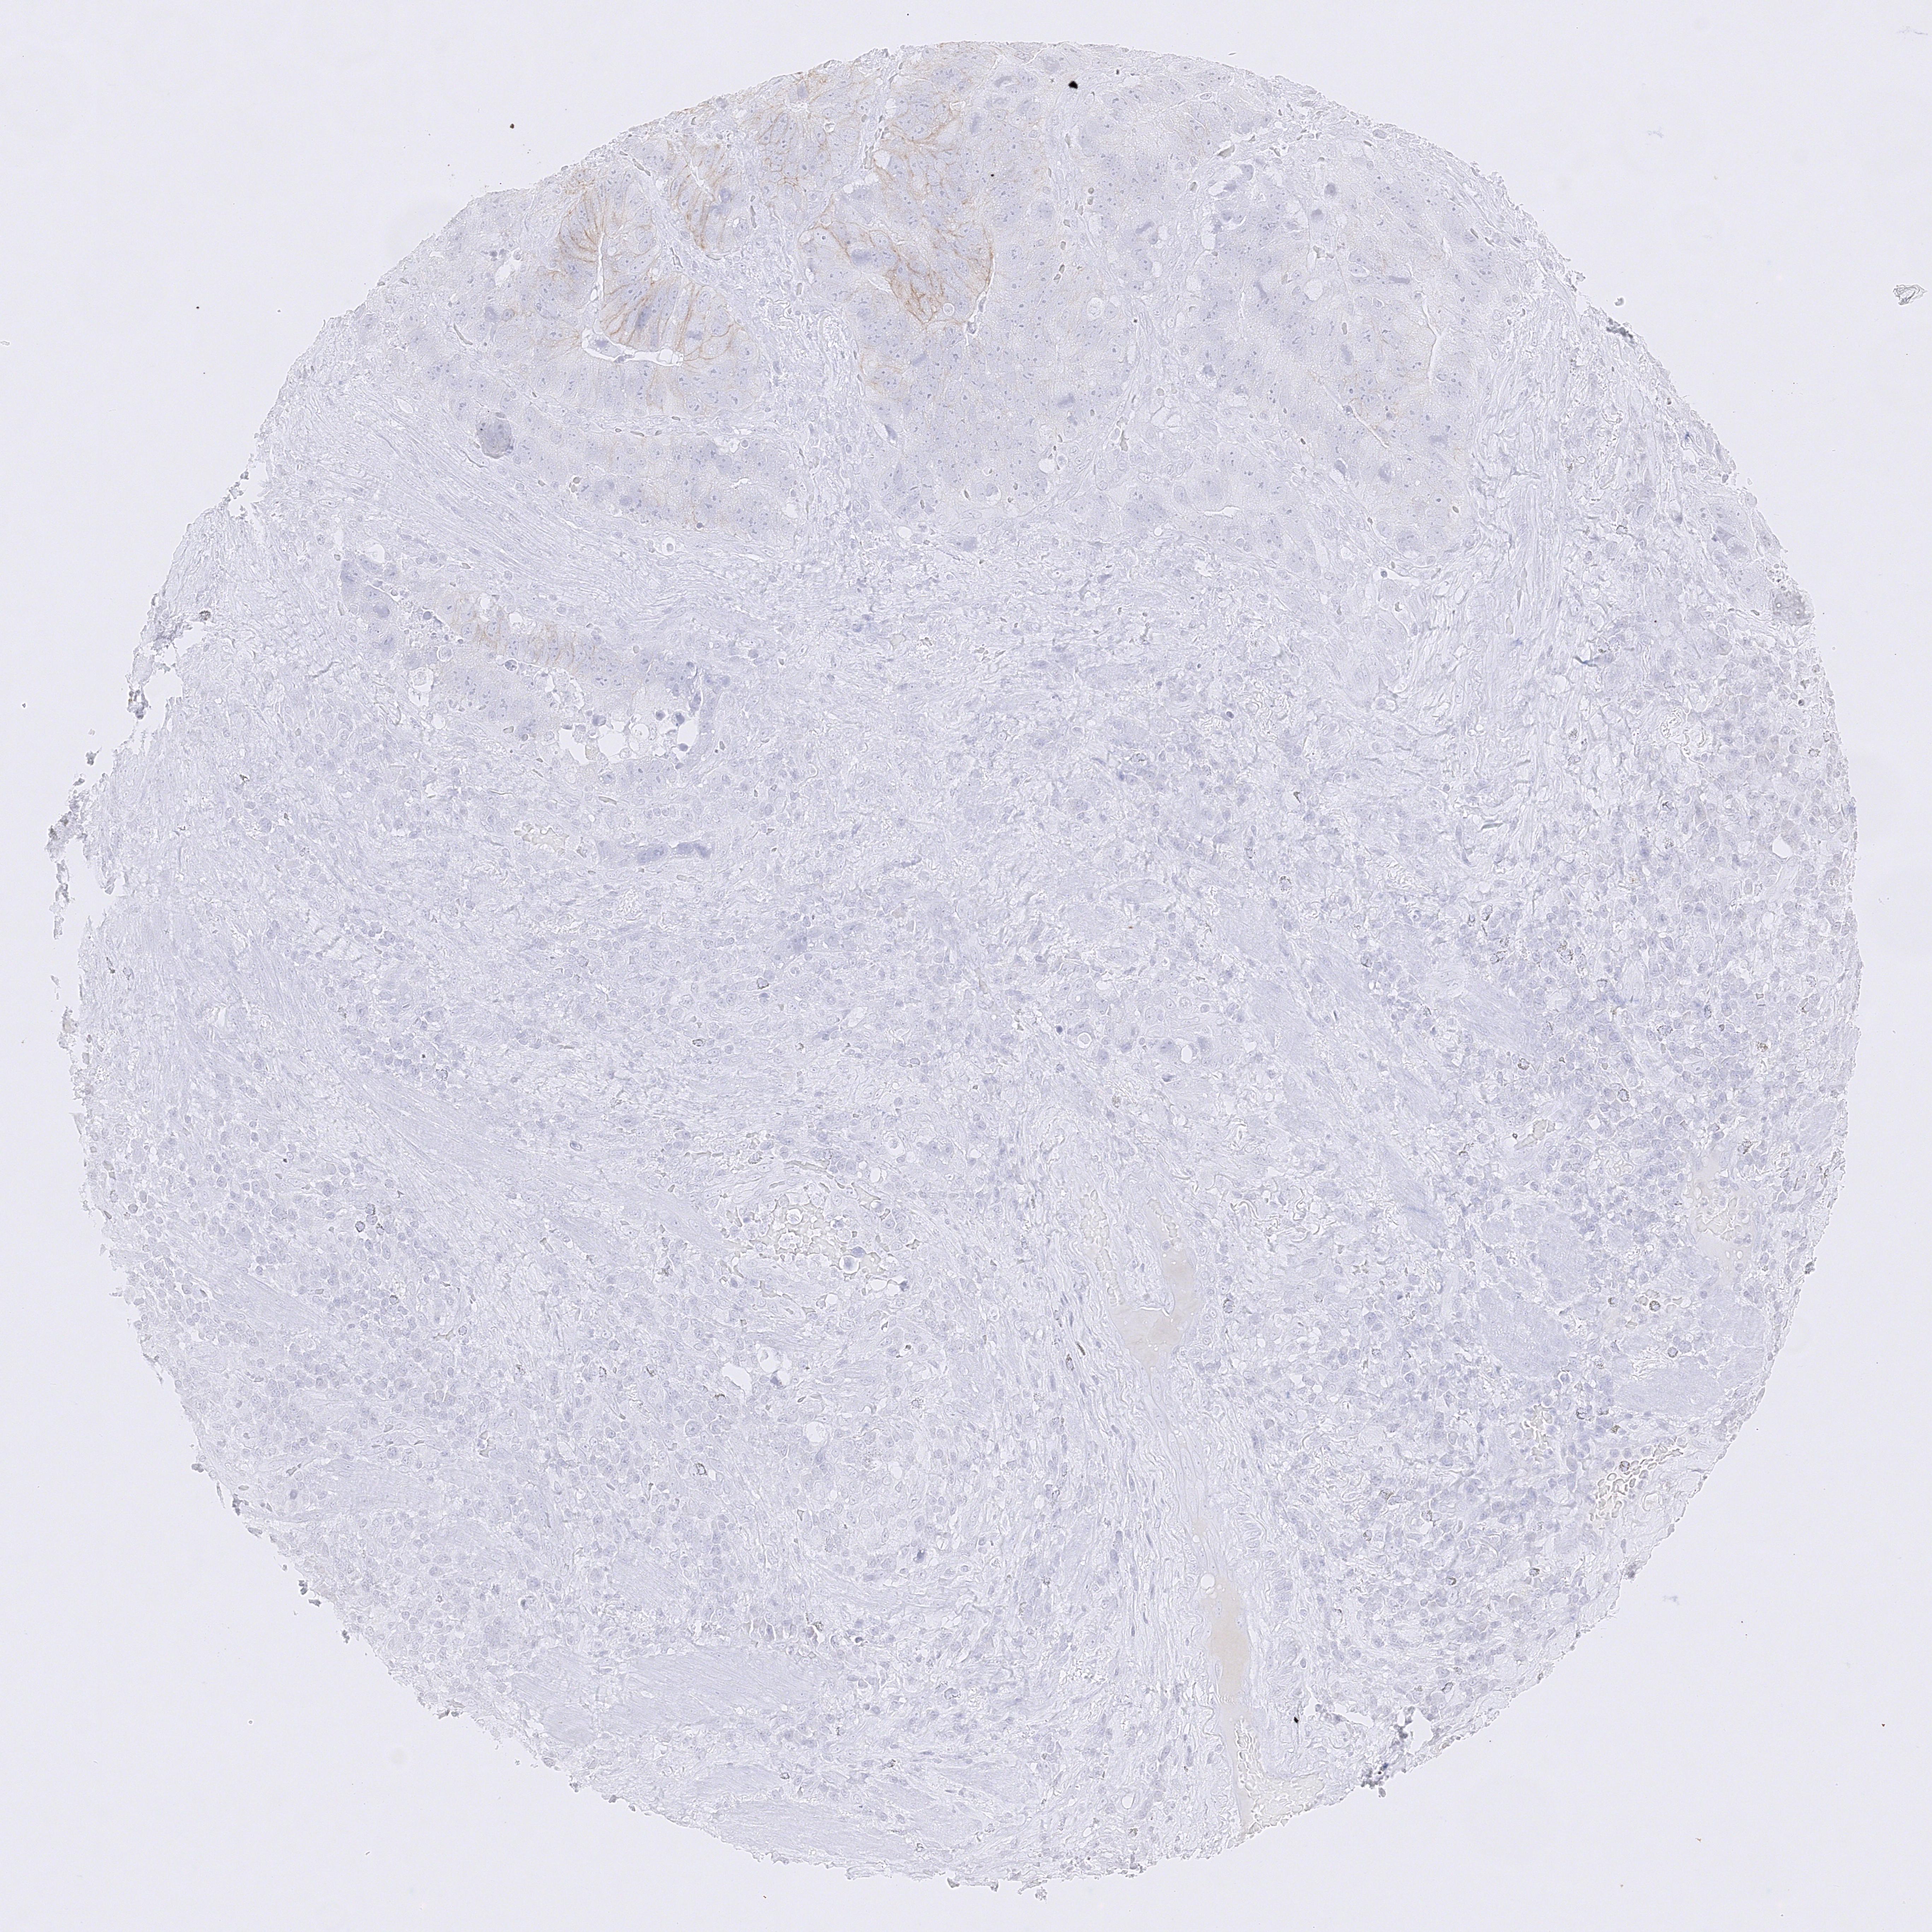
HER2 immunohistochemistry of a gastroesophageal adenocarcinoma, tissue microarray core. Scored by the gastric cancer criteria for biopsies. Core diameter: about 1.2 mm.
HER2 score: 0
Interpretation: negative